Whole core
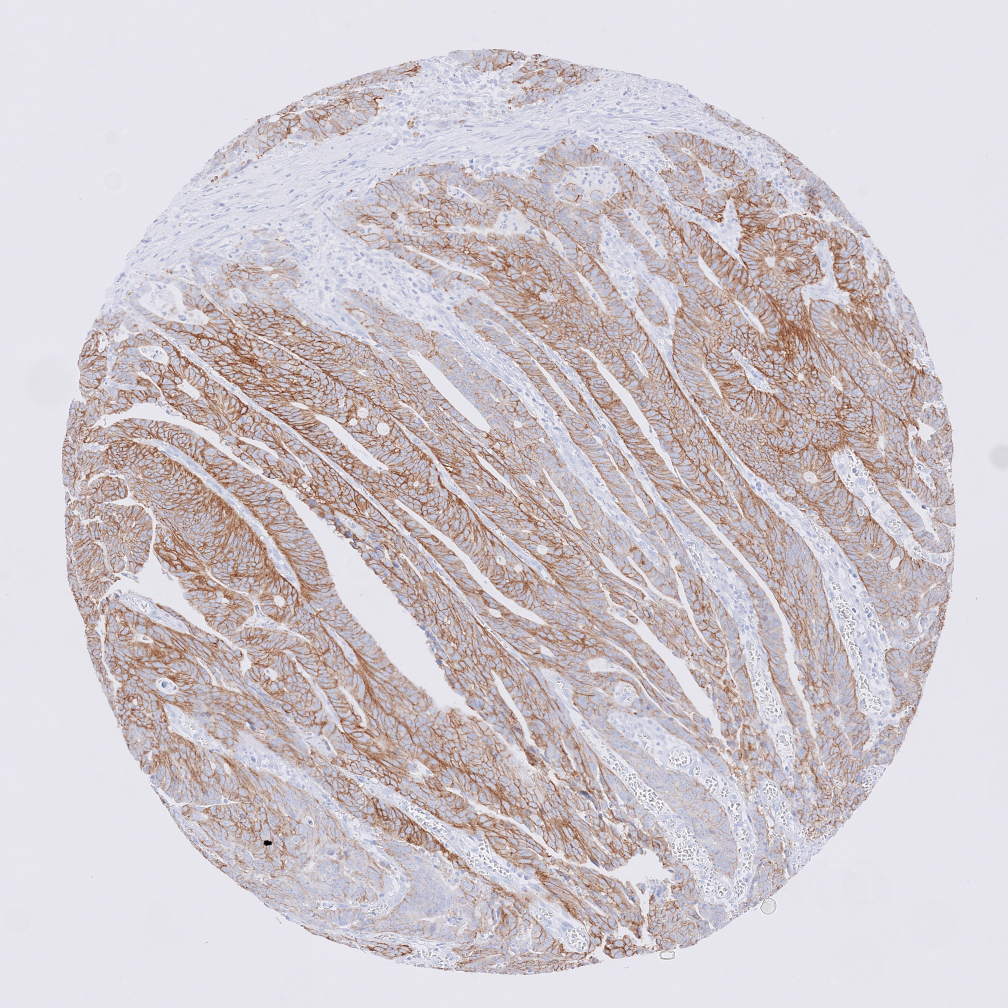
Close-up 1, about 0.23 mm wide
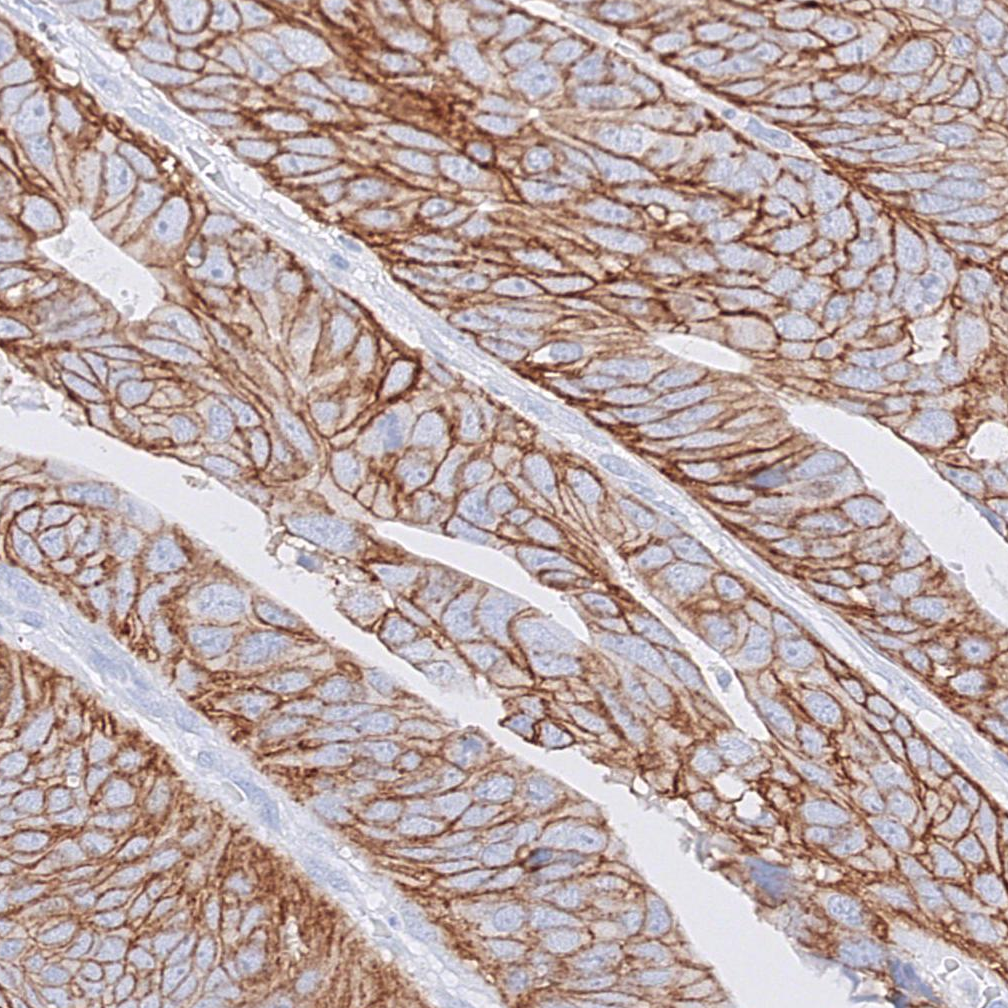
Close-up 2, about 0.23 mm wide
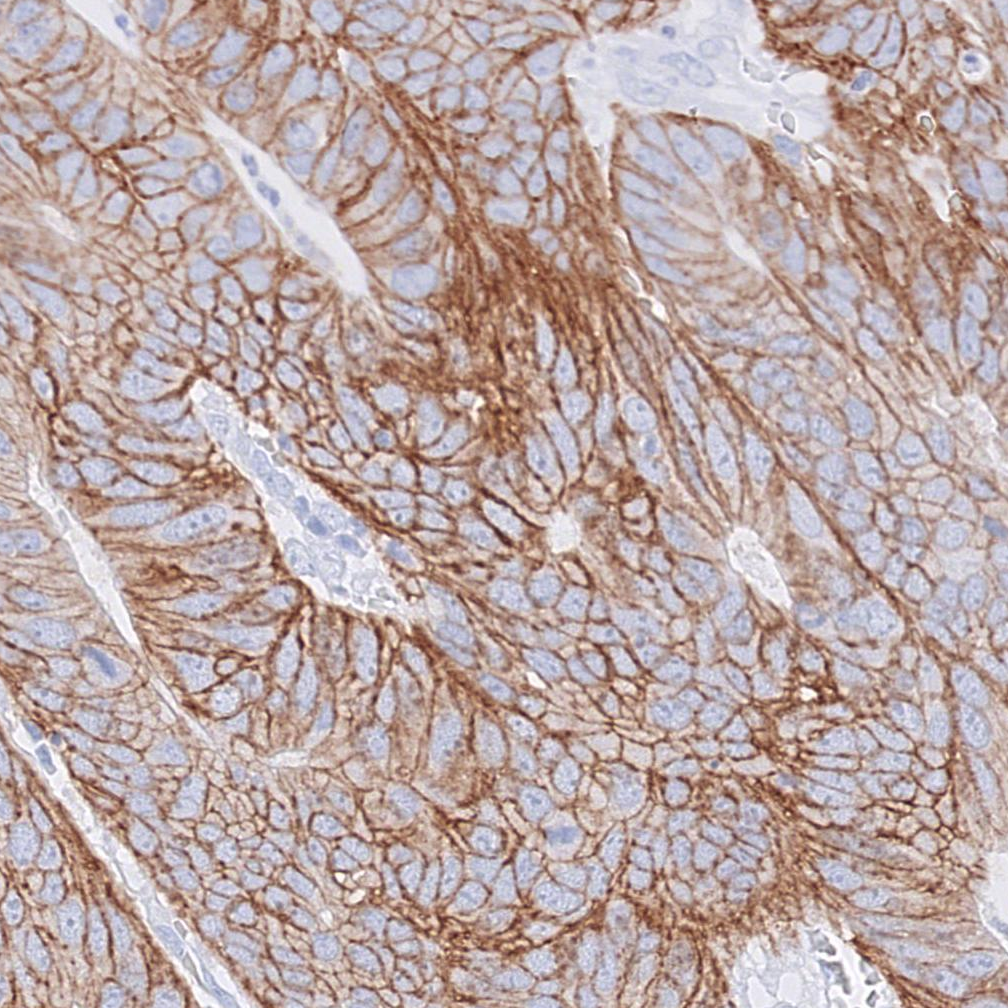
HER2 IHC on a tissue microarray spot of gastroesophageal adenocarcinoma.
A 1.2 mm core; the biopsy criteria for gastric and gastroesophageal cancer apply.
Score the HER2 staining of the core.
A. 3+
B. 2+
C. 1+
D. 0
A. 3+